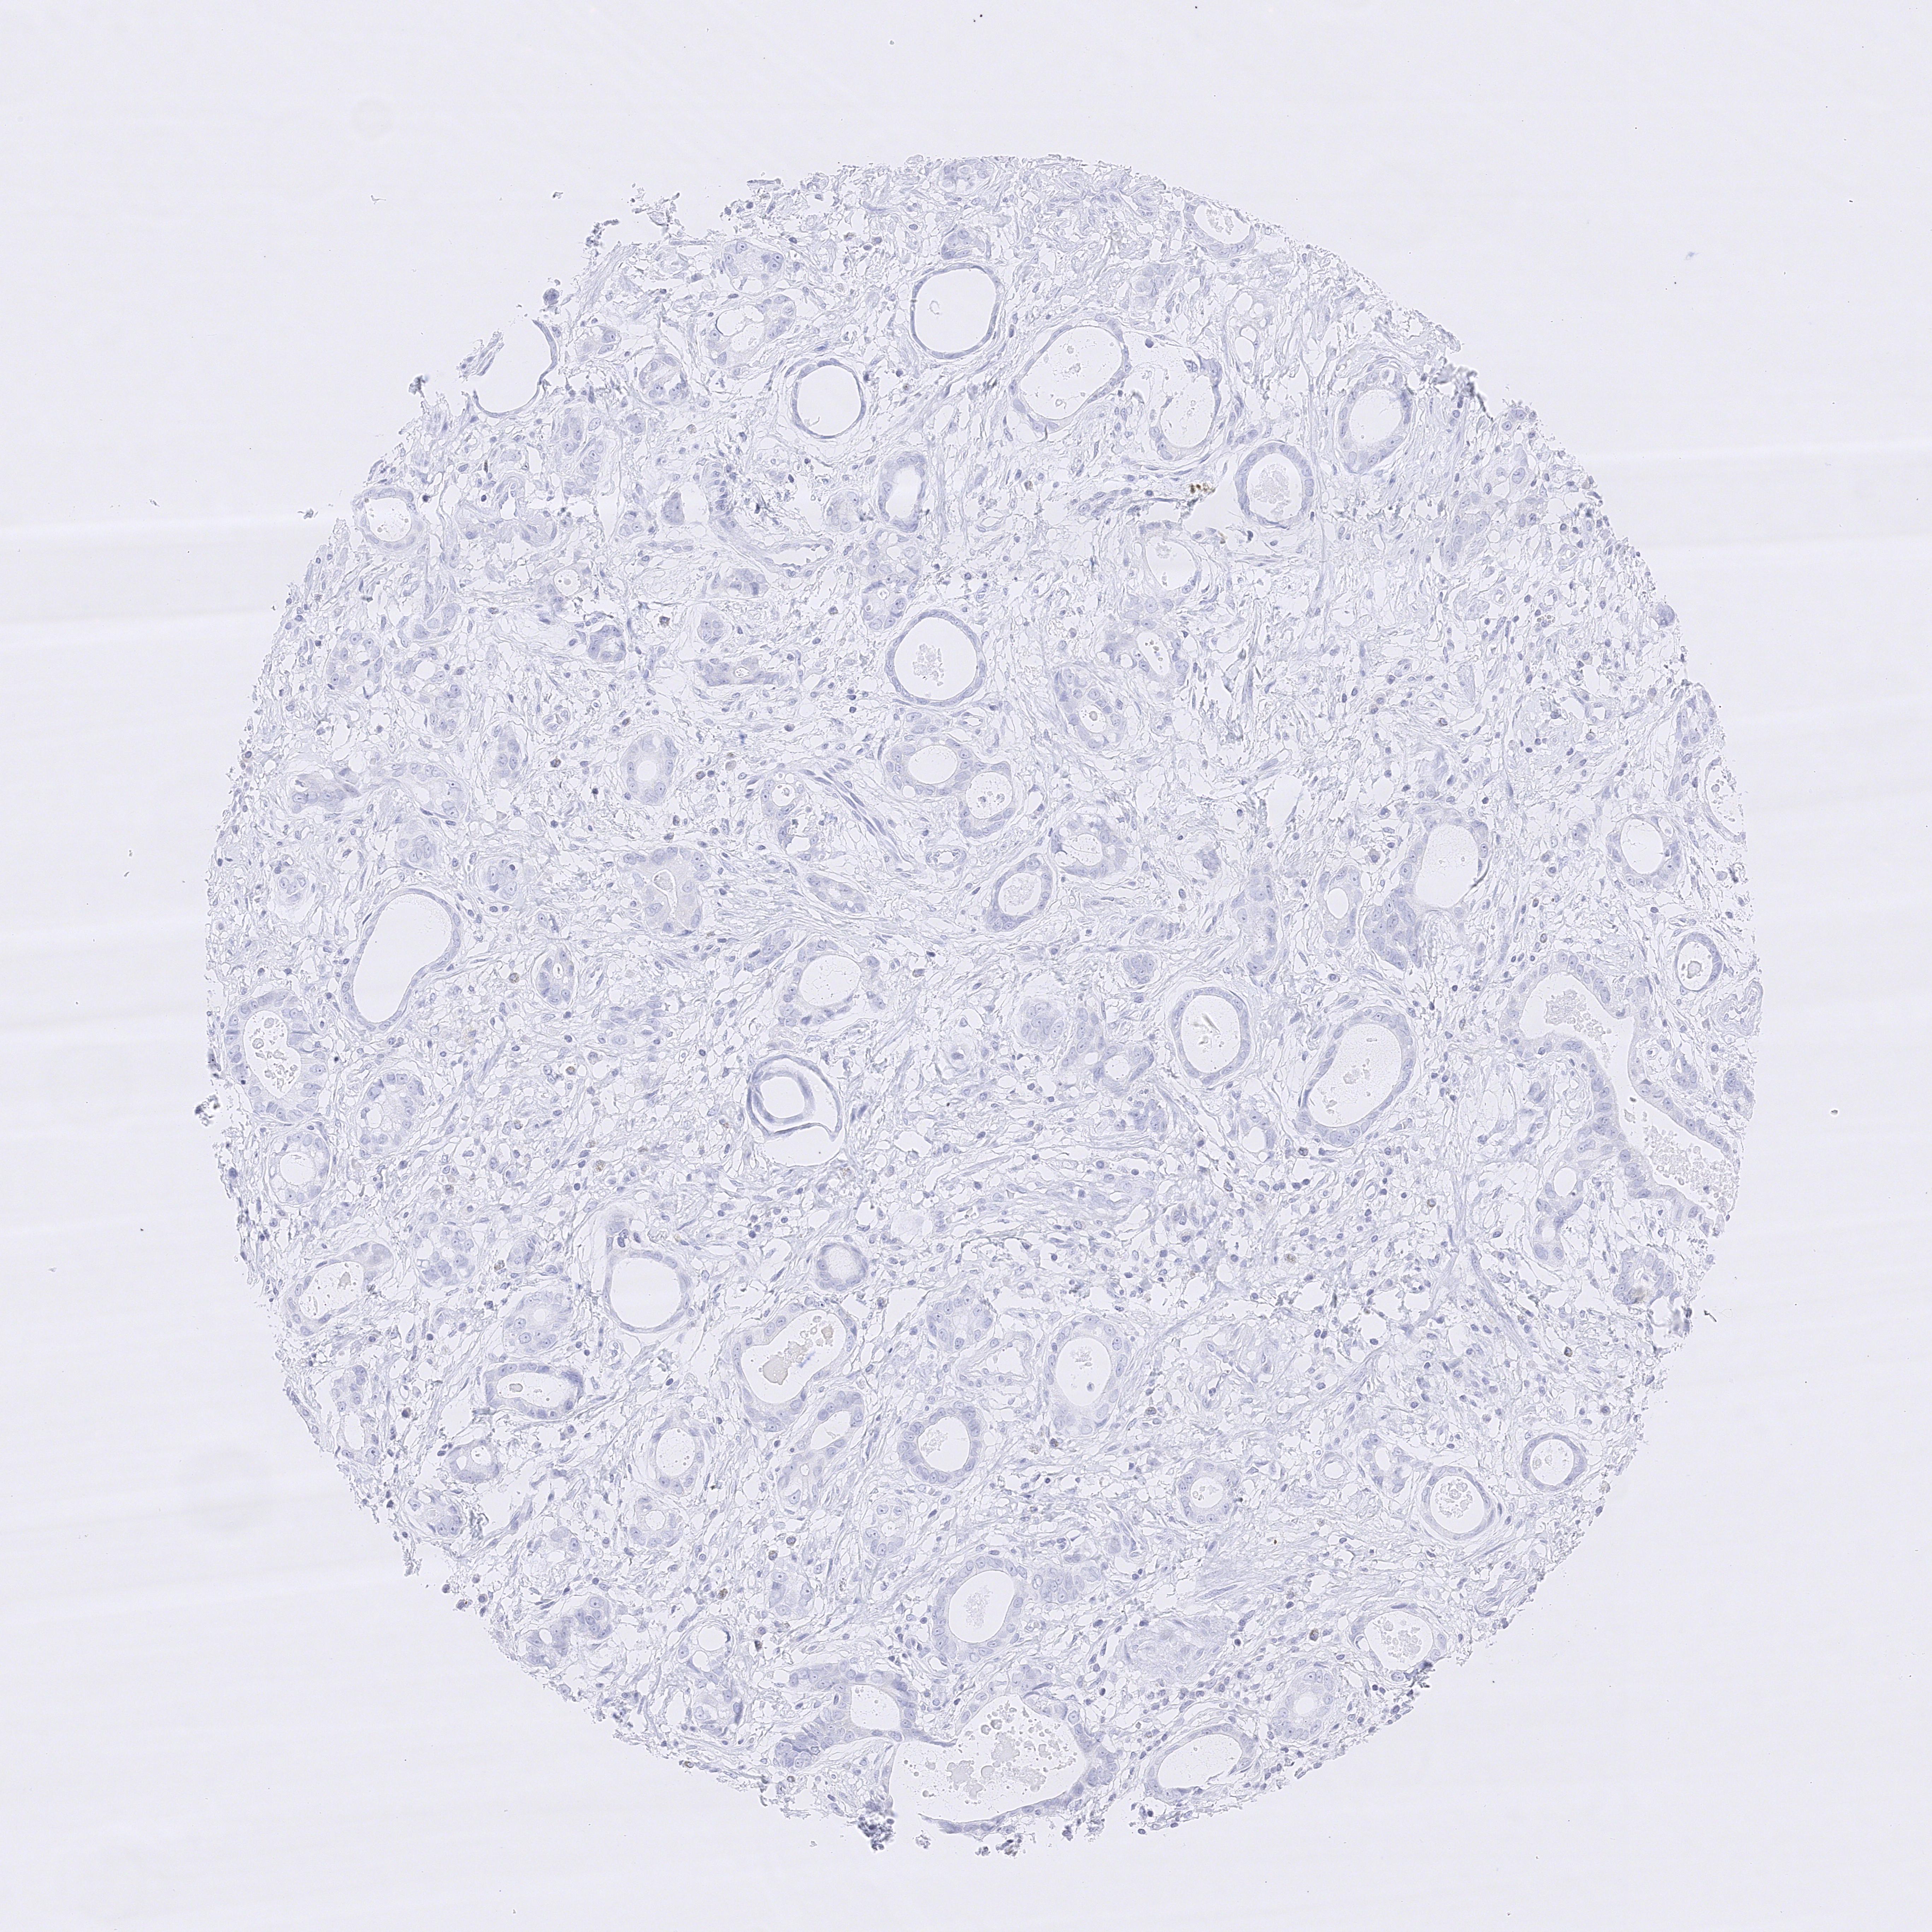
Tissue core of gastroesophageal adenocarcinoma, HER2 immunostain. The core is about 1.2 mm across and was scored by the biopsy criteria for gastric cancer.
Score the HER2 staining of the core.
IHC score: 0 (negative).